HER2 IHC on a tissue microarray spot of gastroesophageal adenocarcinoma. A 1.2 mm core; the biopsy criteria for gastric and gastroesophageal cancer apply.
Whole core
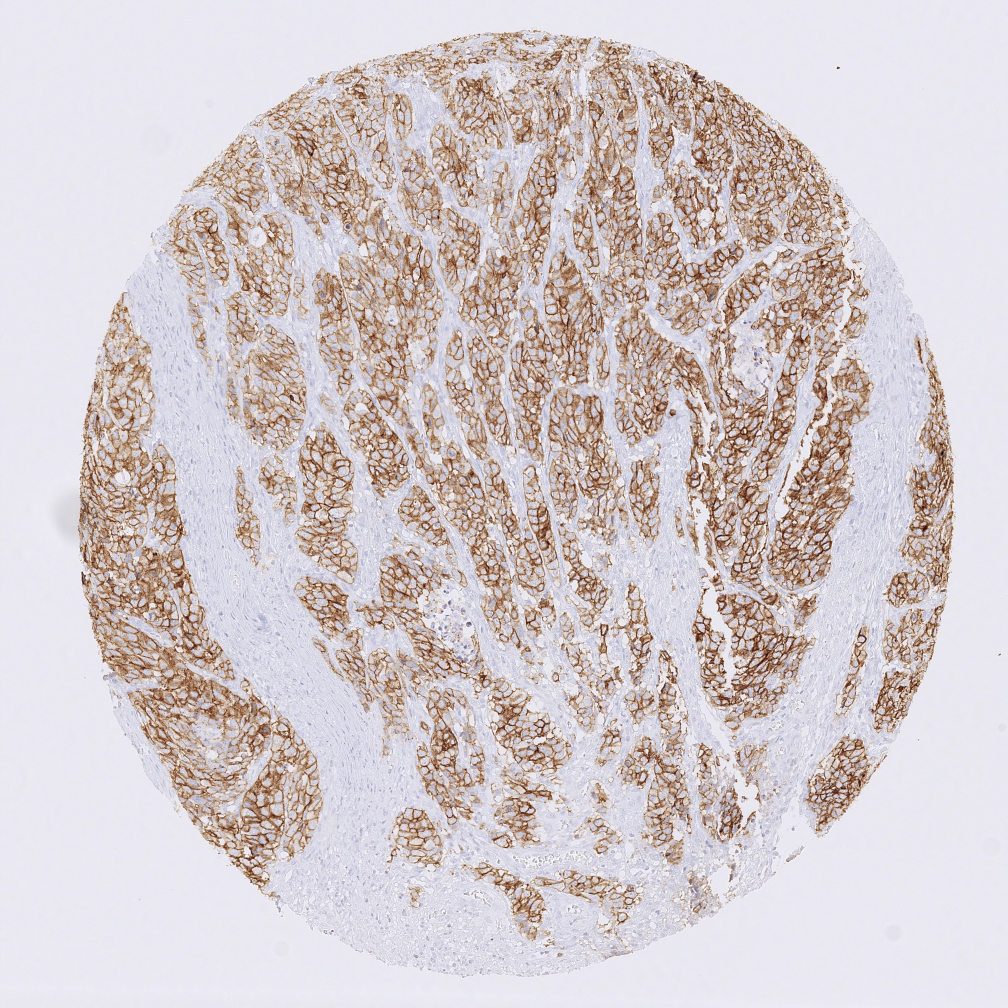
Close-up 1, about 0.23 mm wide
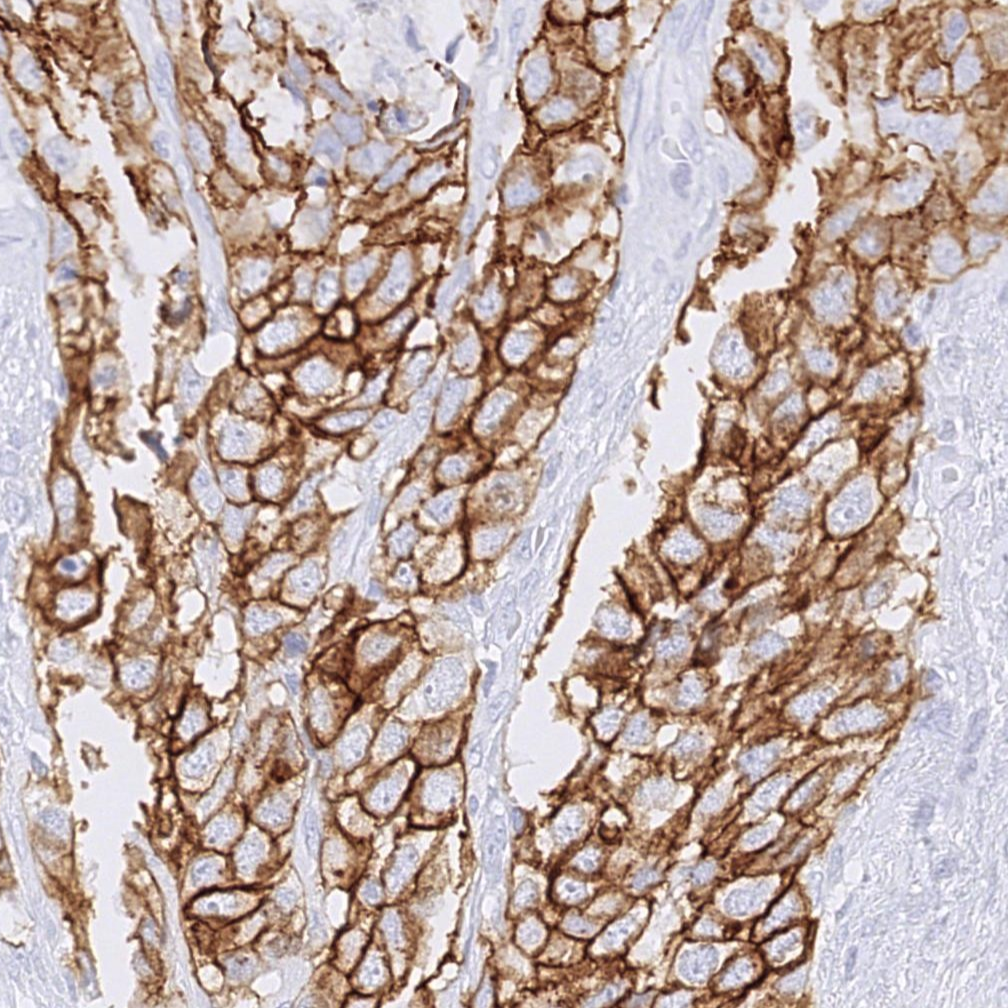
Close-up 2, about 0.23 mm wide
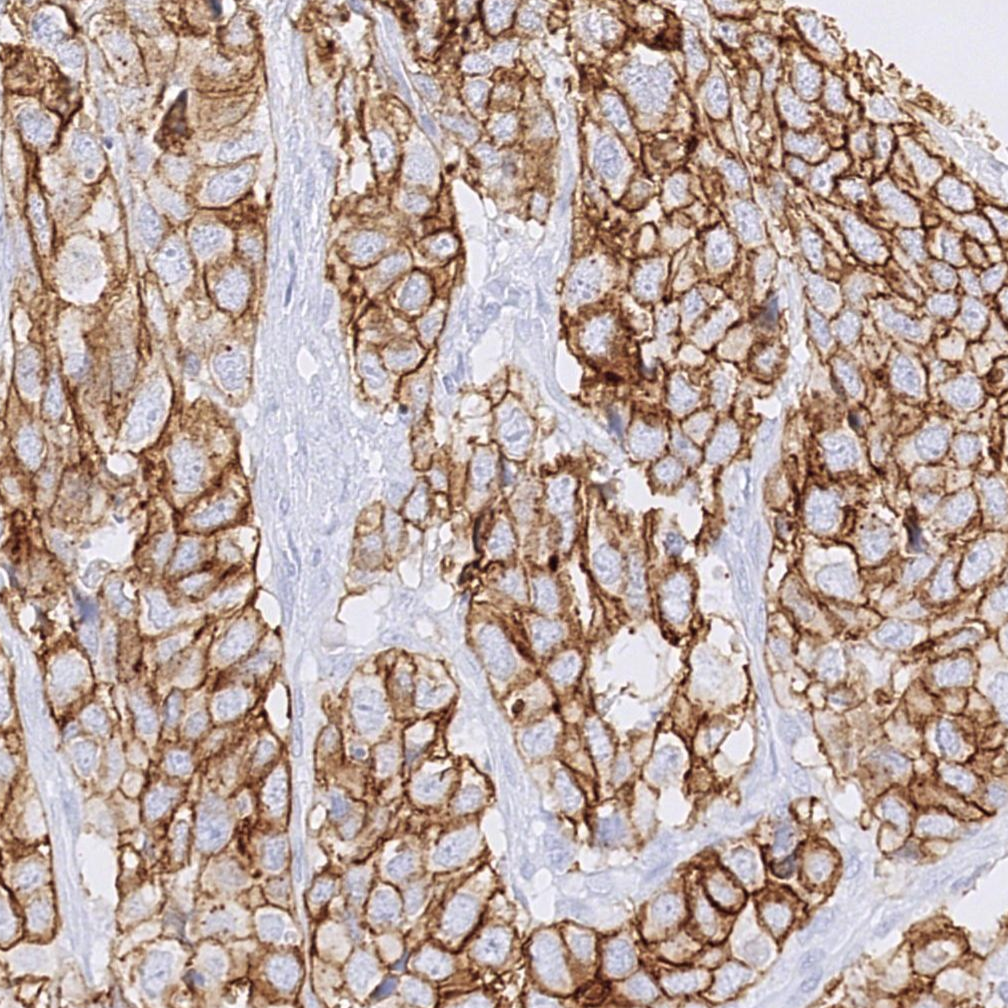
HER2 IHC score: 3+
Interpretation: positive